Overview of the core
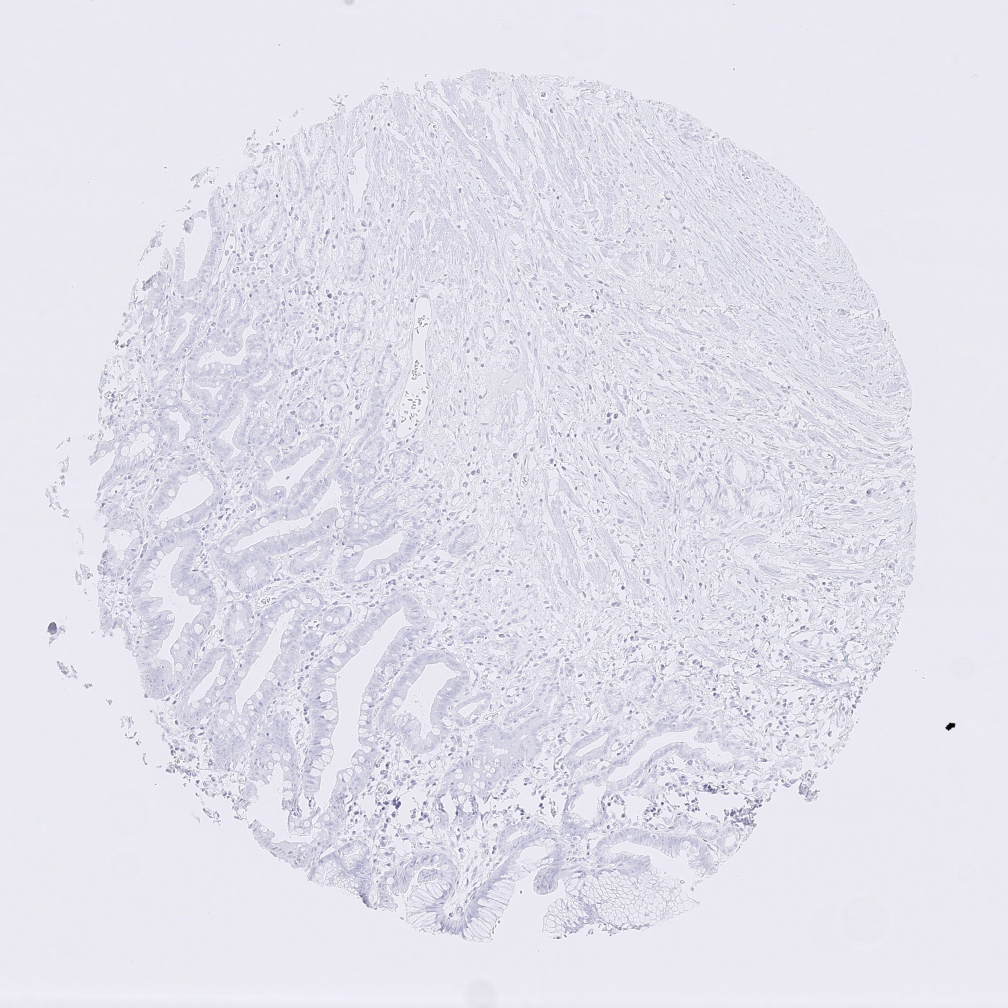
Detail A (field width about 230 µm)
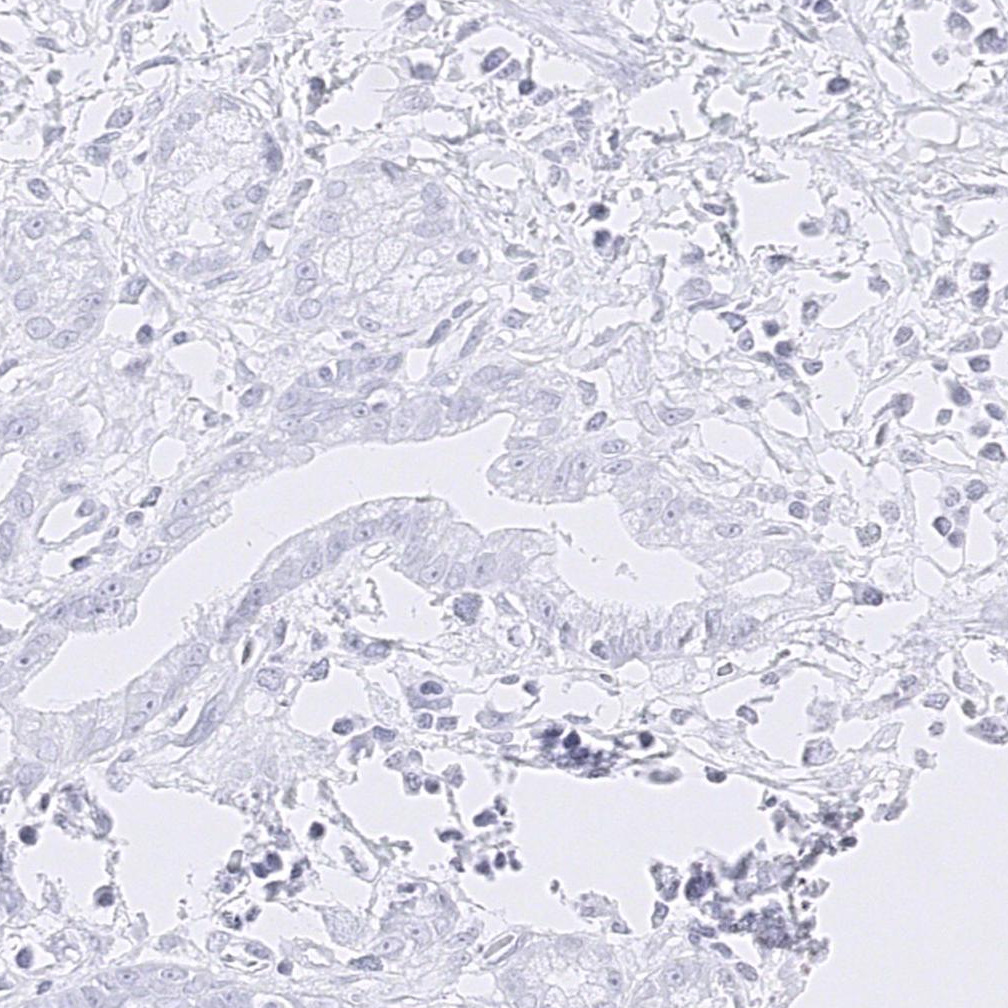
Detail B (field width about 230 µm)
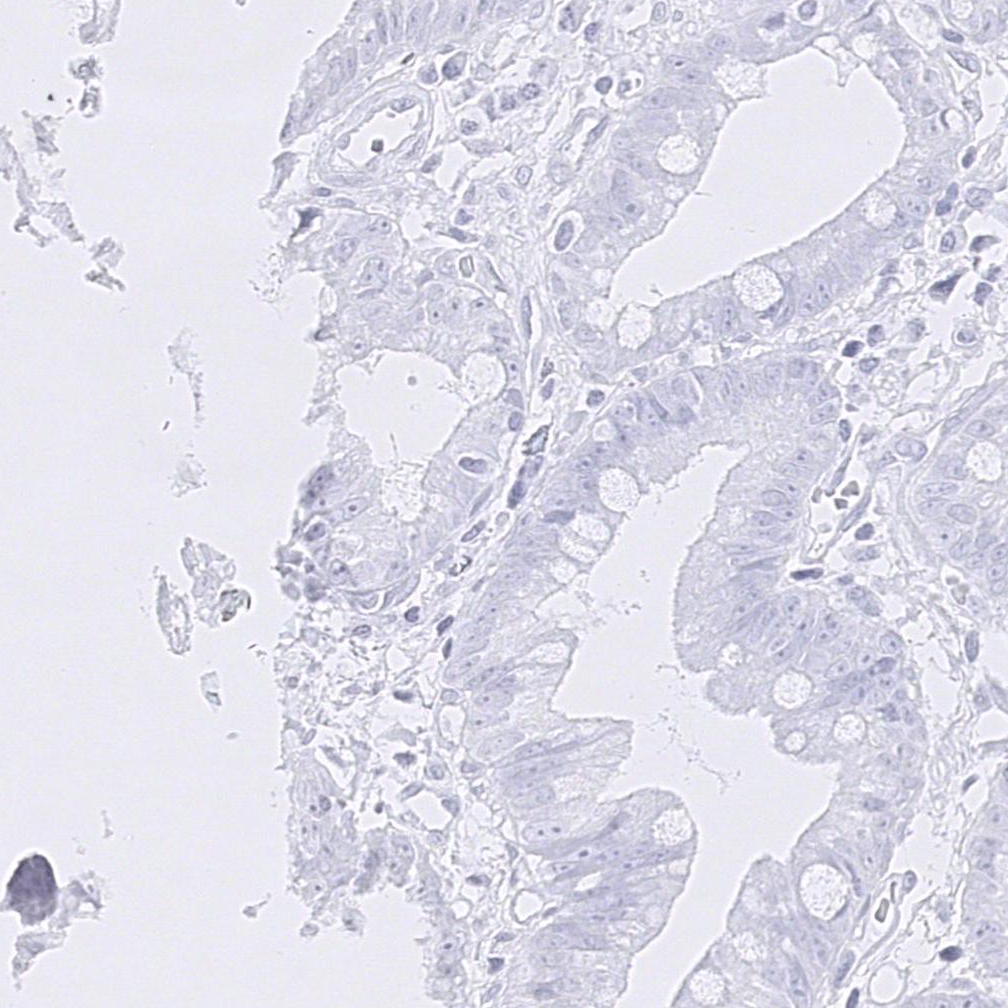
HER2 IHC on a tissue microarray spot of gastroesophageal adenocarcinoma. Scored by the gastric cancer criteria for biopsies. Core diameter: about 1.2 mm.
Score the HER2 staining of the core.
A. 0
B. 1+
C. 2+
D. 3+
A. 0